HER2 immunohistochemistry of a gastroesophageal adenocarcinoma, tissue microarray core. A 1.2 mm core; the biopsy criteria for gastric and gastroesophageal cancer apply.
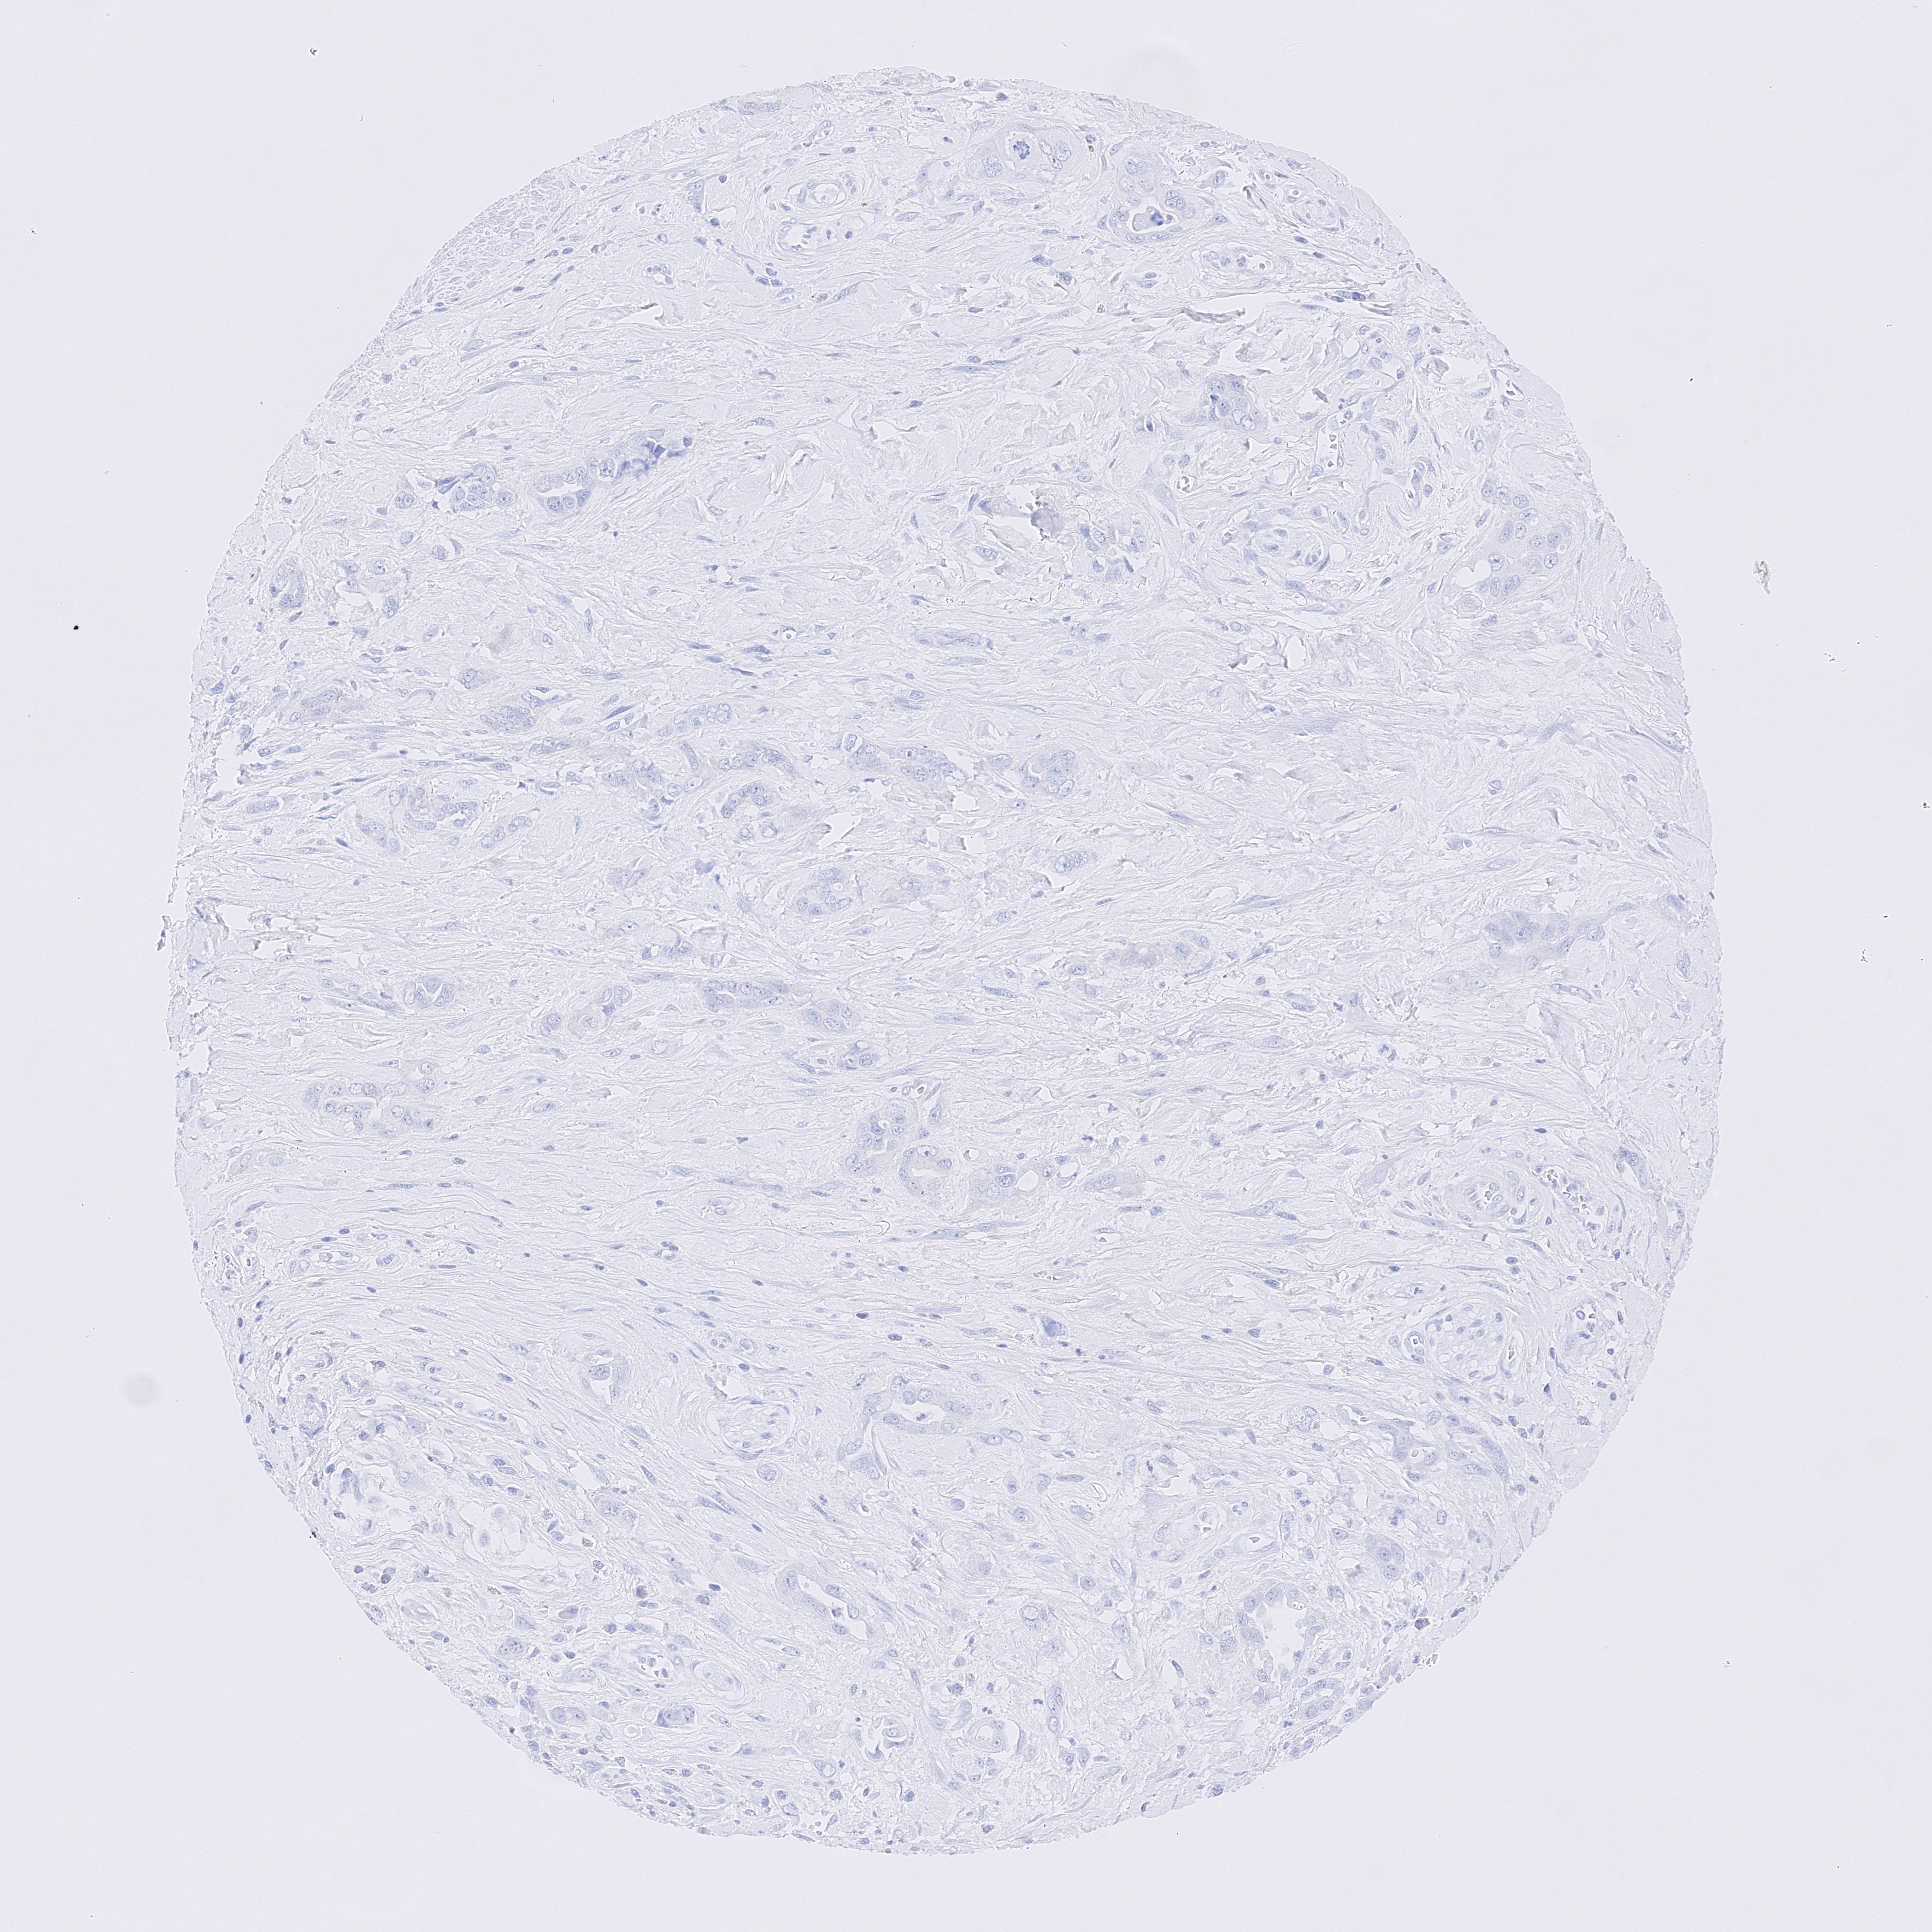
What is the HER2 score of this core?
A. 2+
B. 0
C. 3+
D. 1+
B. 0